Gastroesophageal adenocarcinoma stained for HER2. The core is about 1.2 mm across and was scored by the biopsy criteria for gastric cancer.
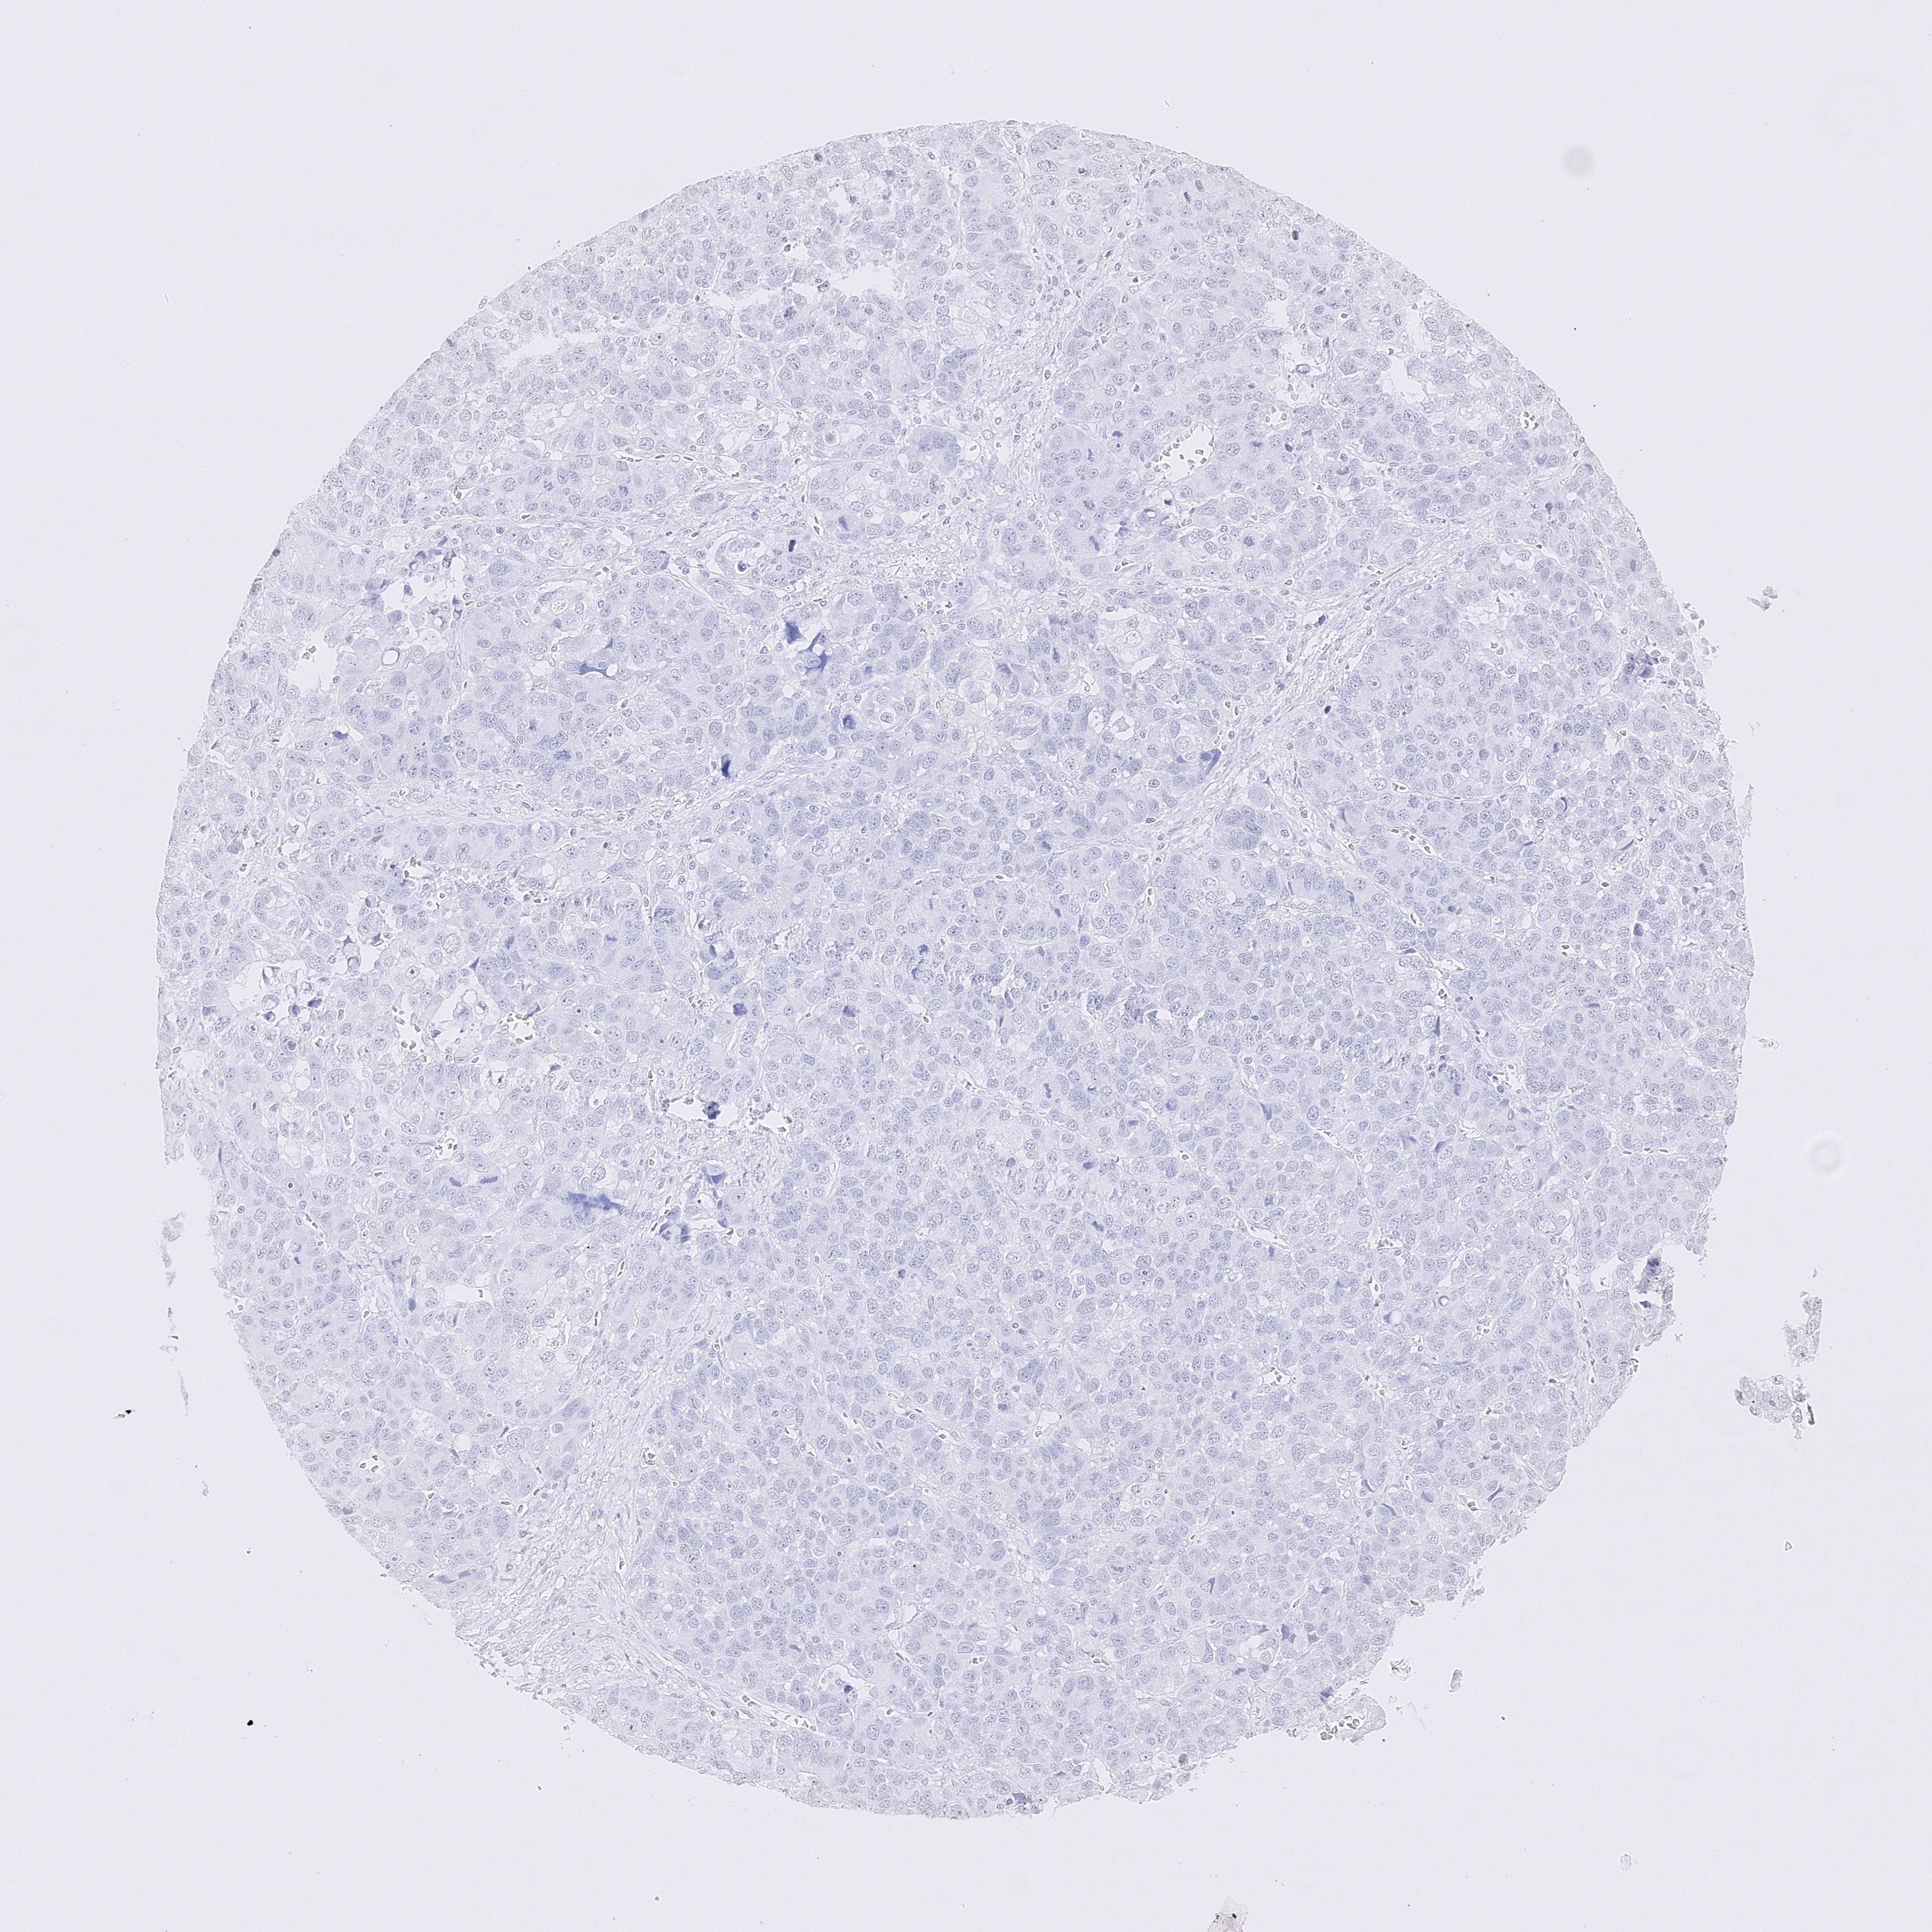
HER2 score: 0
Interpretation: negative